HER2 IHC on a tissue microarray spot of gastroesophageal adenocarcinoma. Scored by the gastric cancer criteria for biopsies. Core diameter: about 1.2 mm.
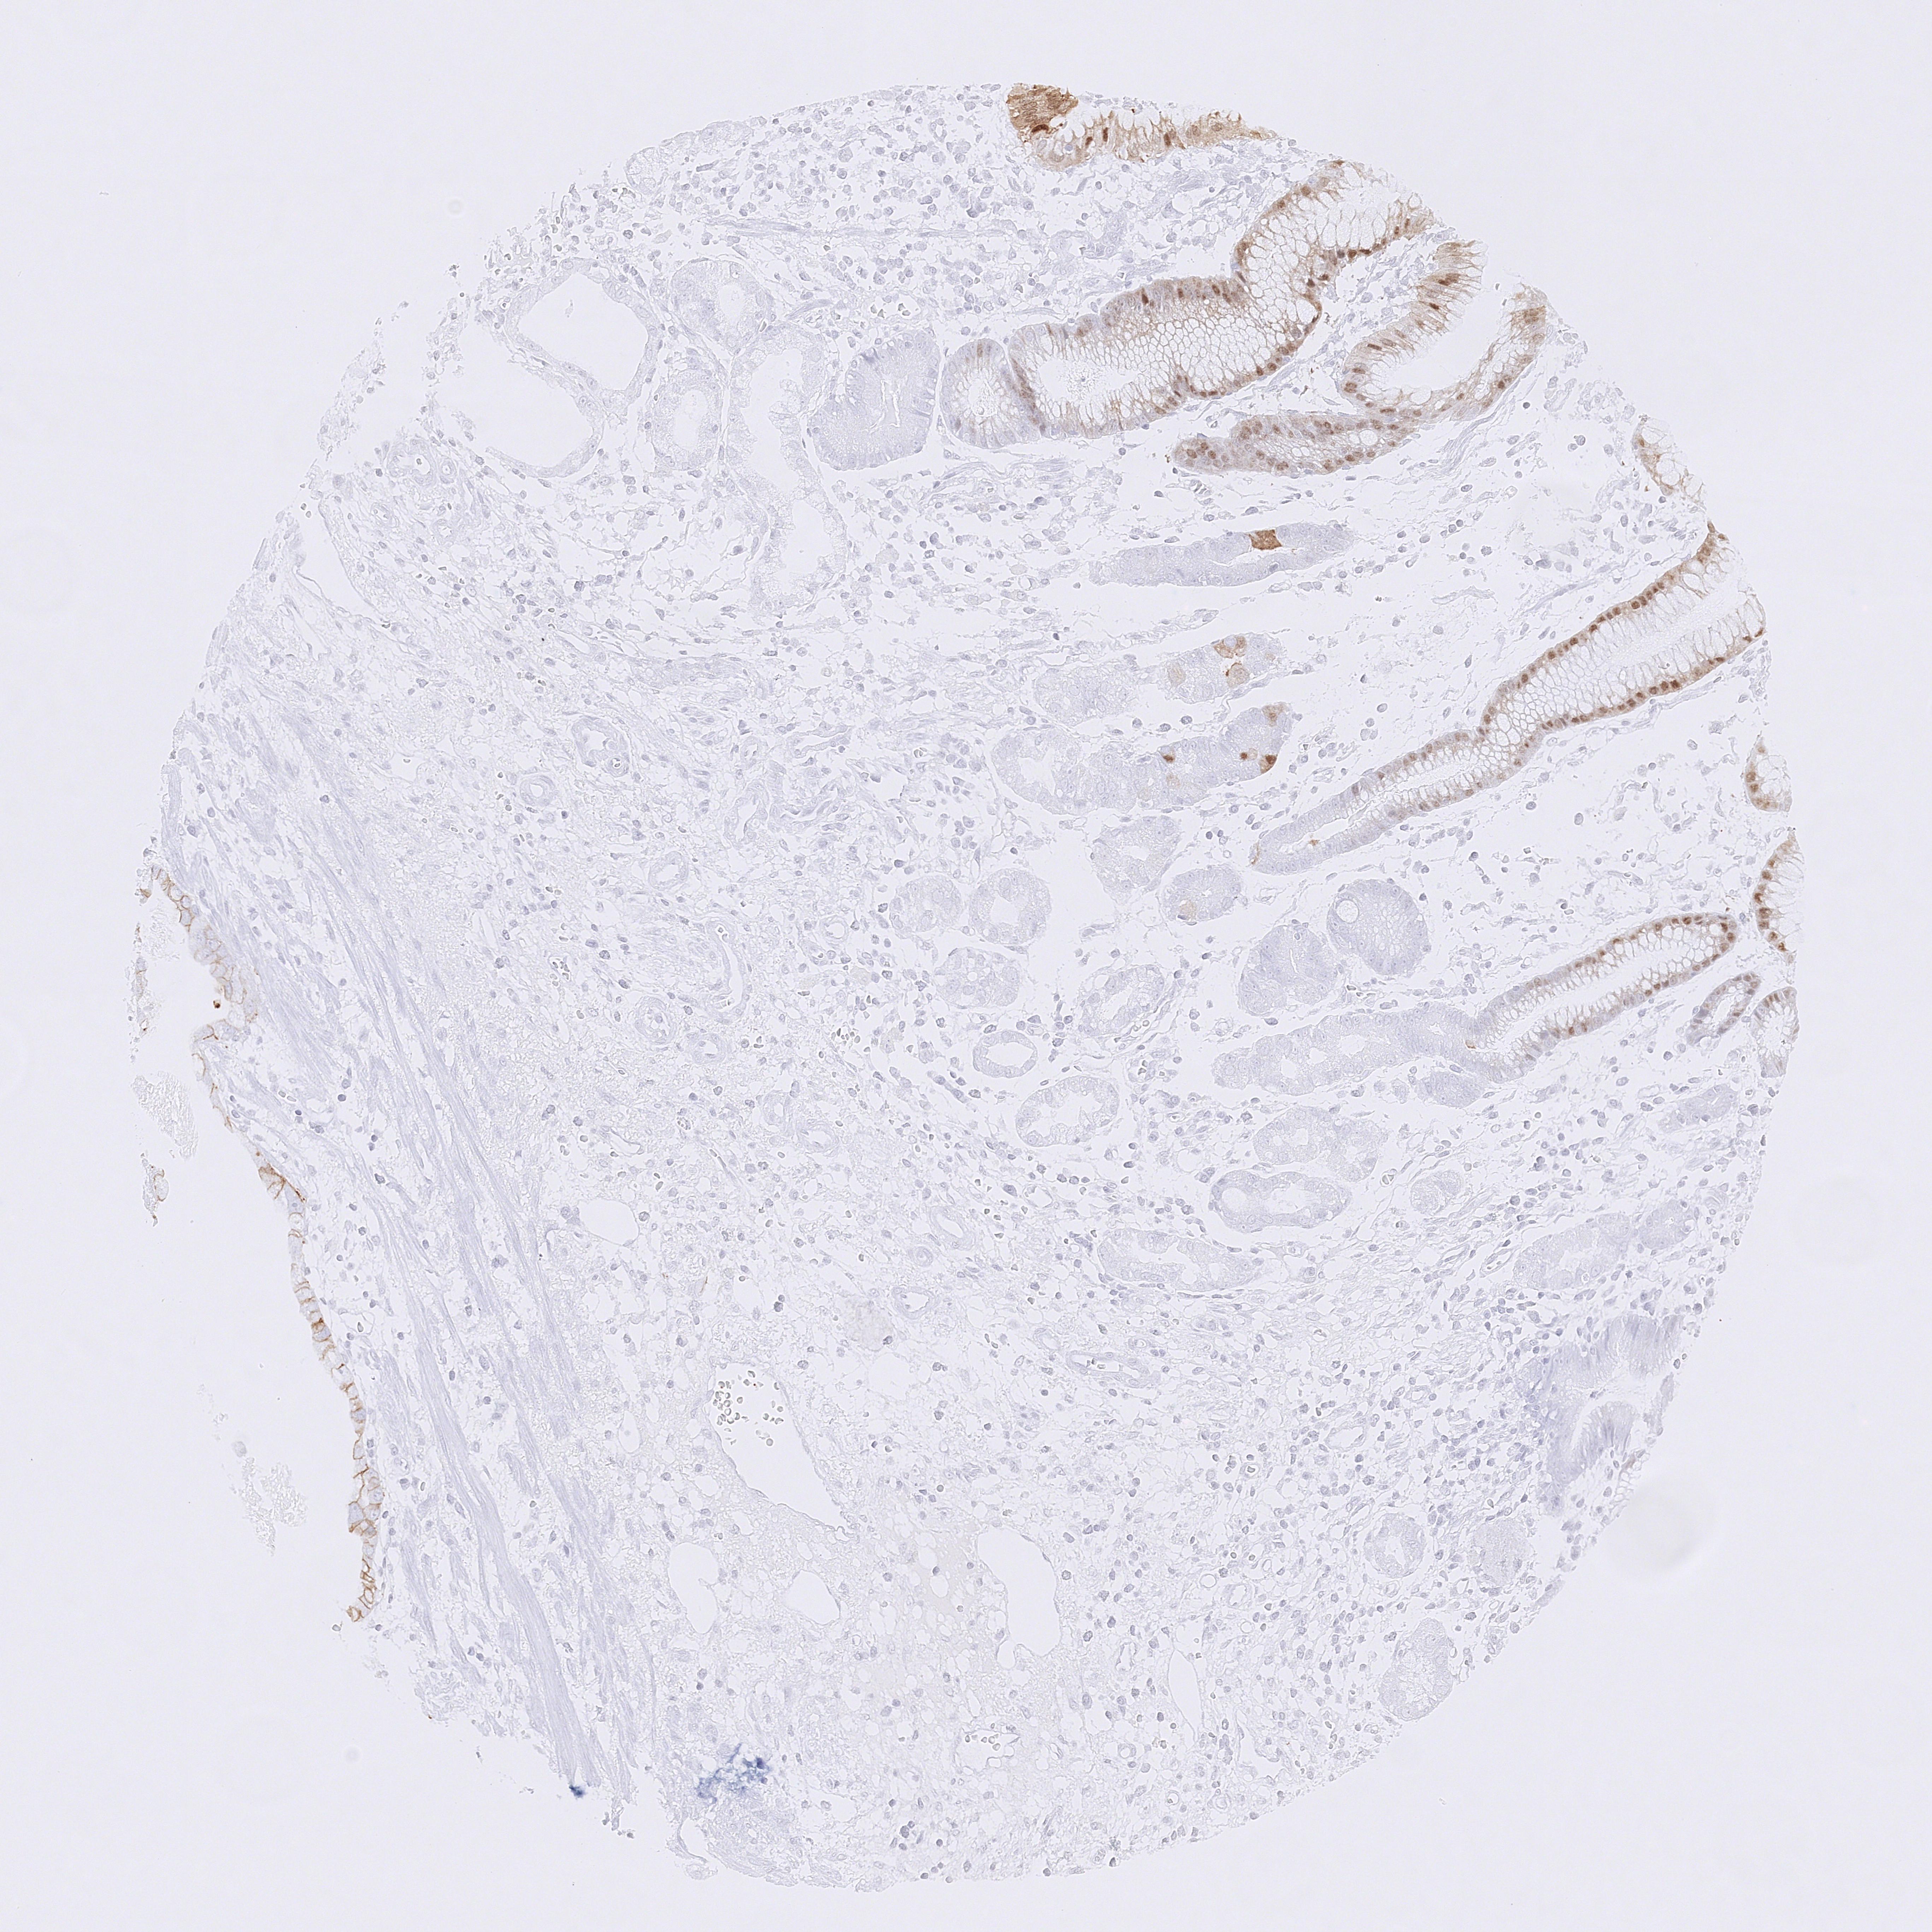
IHC score: 2+
Interpretation: equivocal
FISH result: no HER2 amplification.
Final HER2 status: negative.